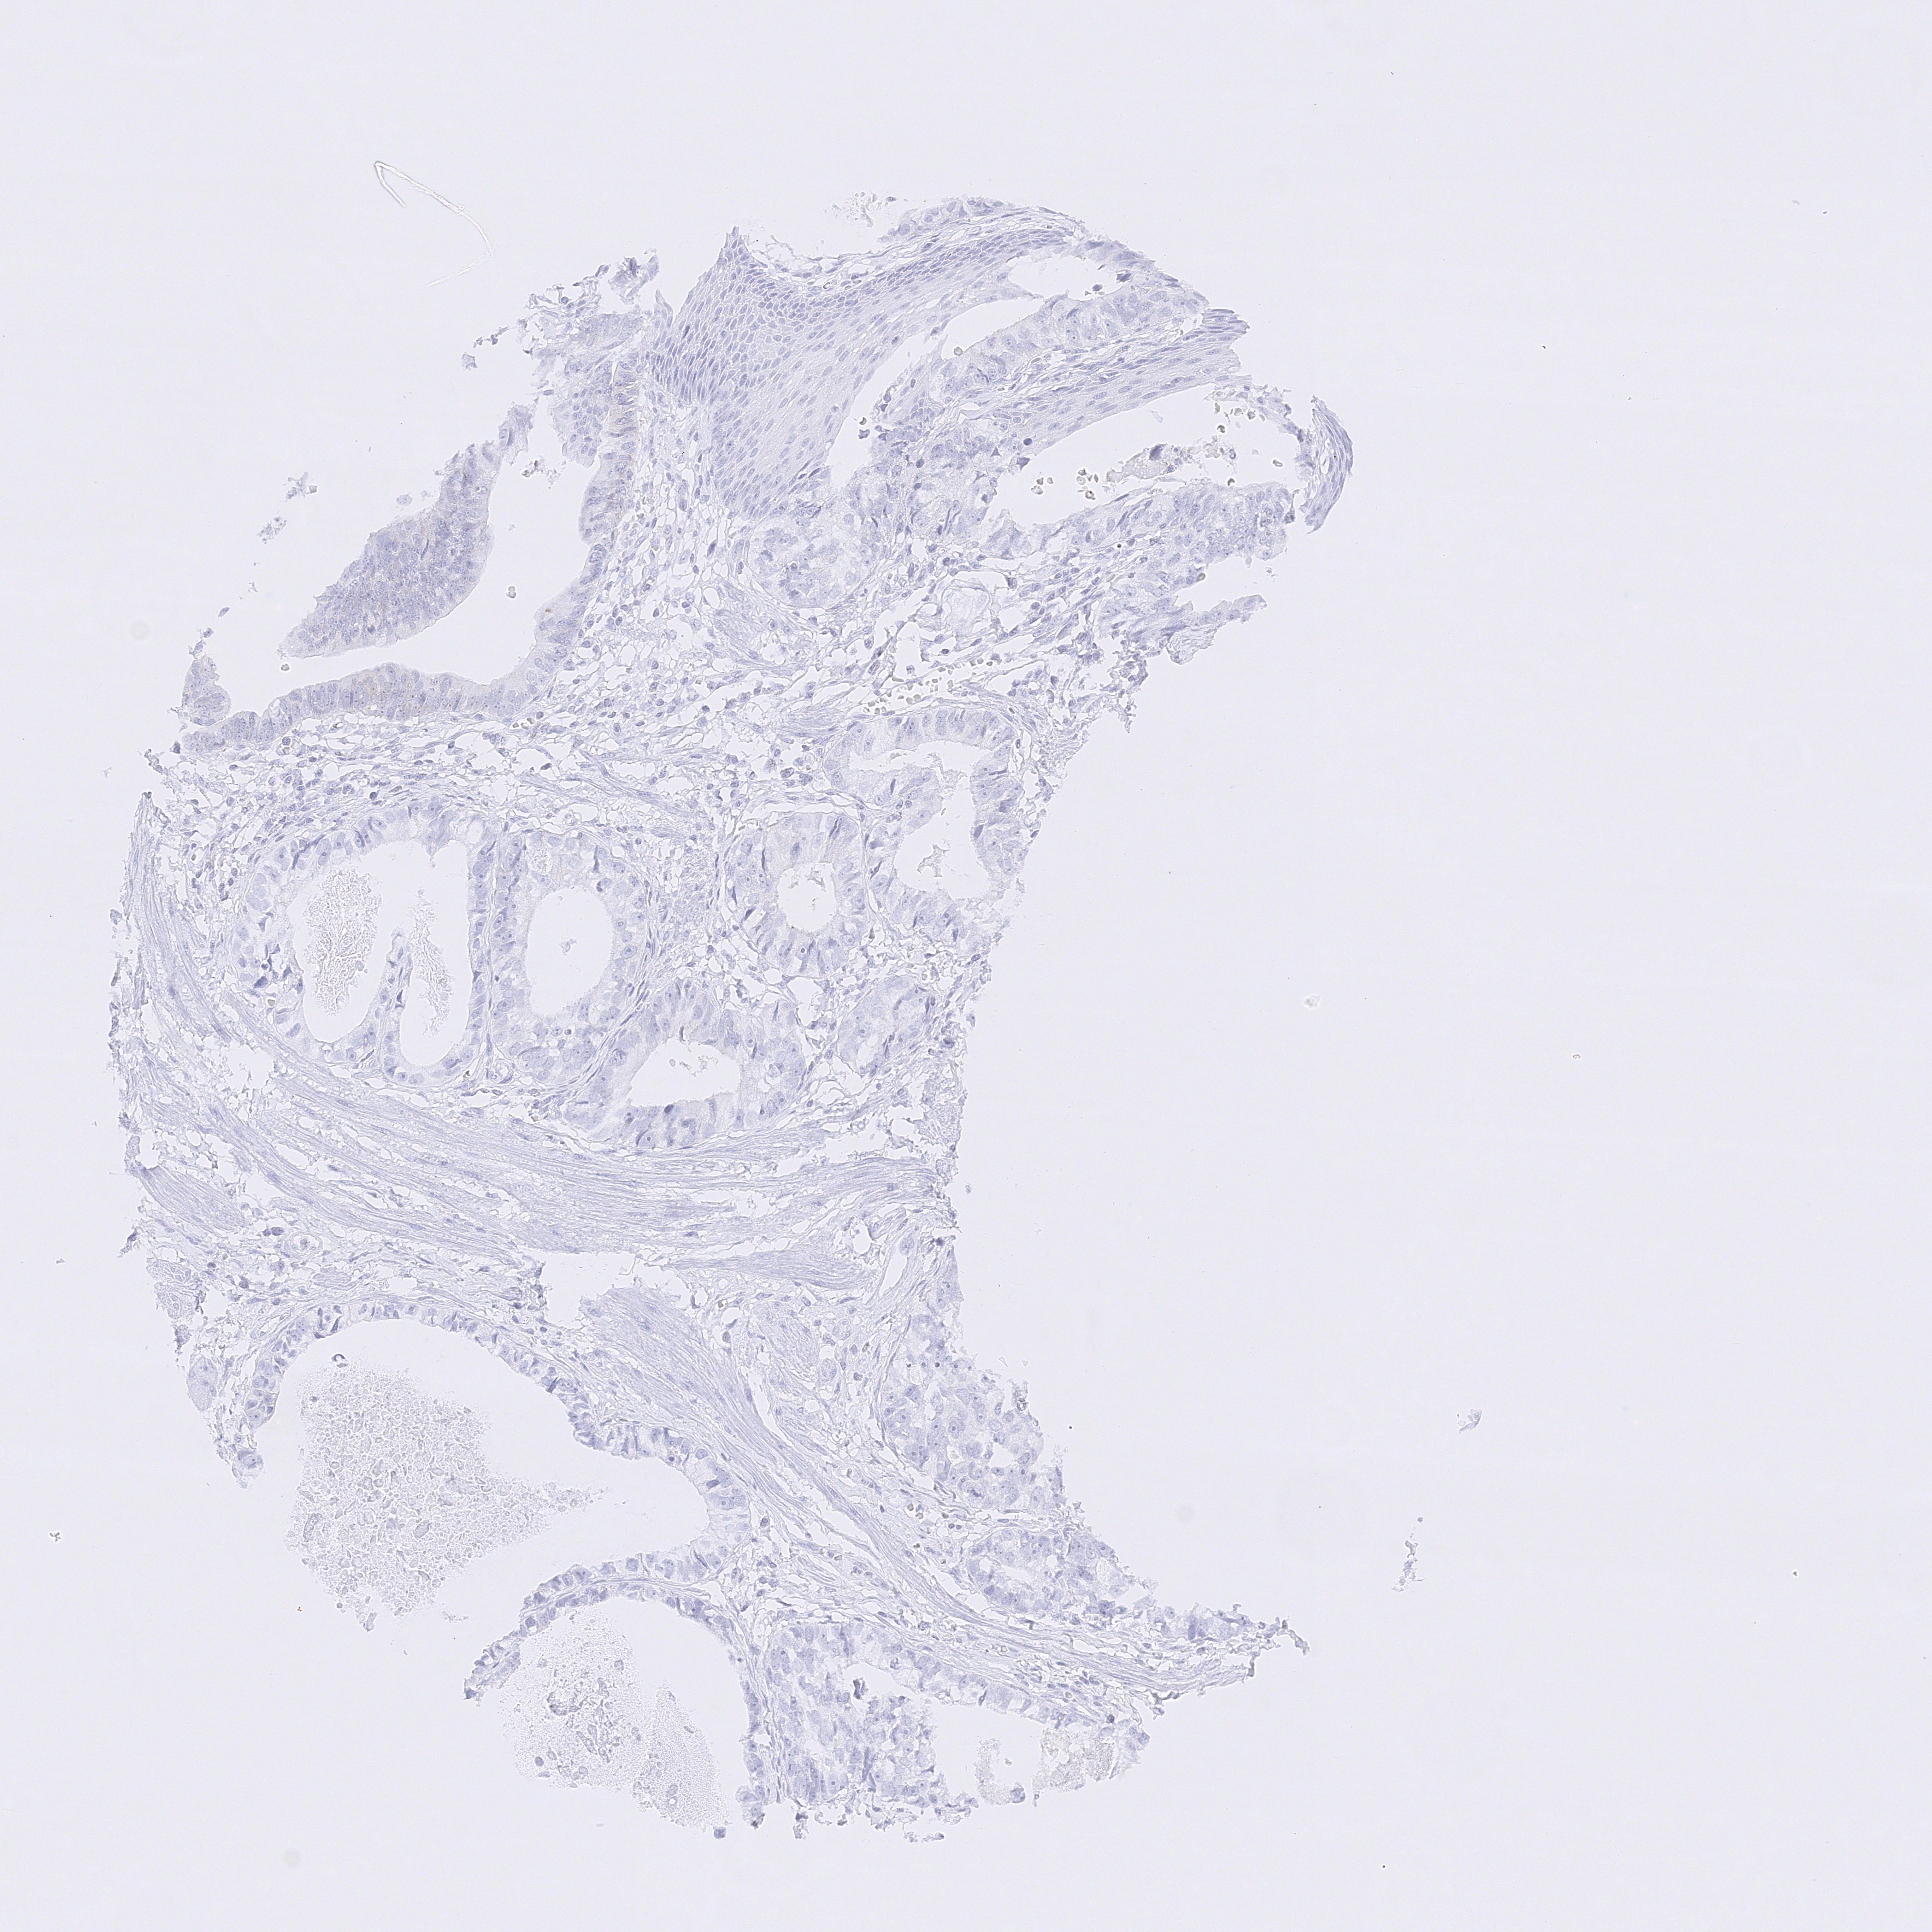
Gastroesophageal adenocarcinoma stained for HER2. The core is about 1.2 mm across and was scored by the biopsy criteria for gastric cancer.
HER2 IHC score: 0
Interpretation: negative